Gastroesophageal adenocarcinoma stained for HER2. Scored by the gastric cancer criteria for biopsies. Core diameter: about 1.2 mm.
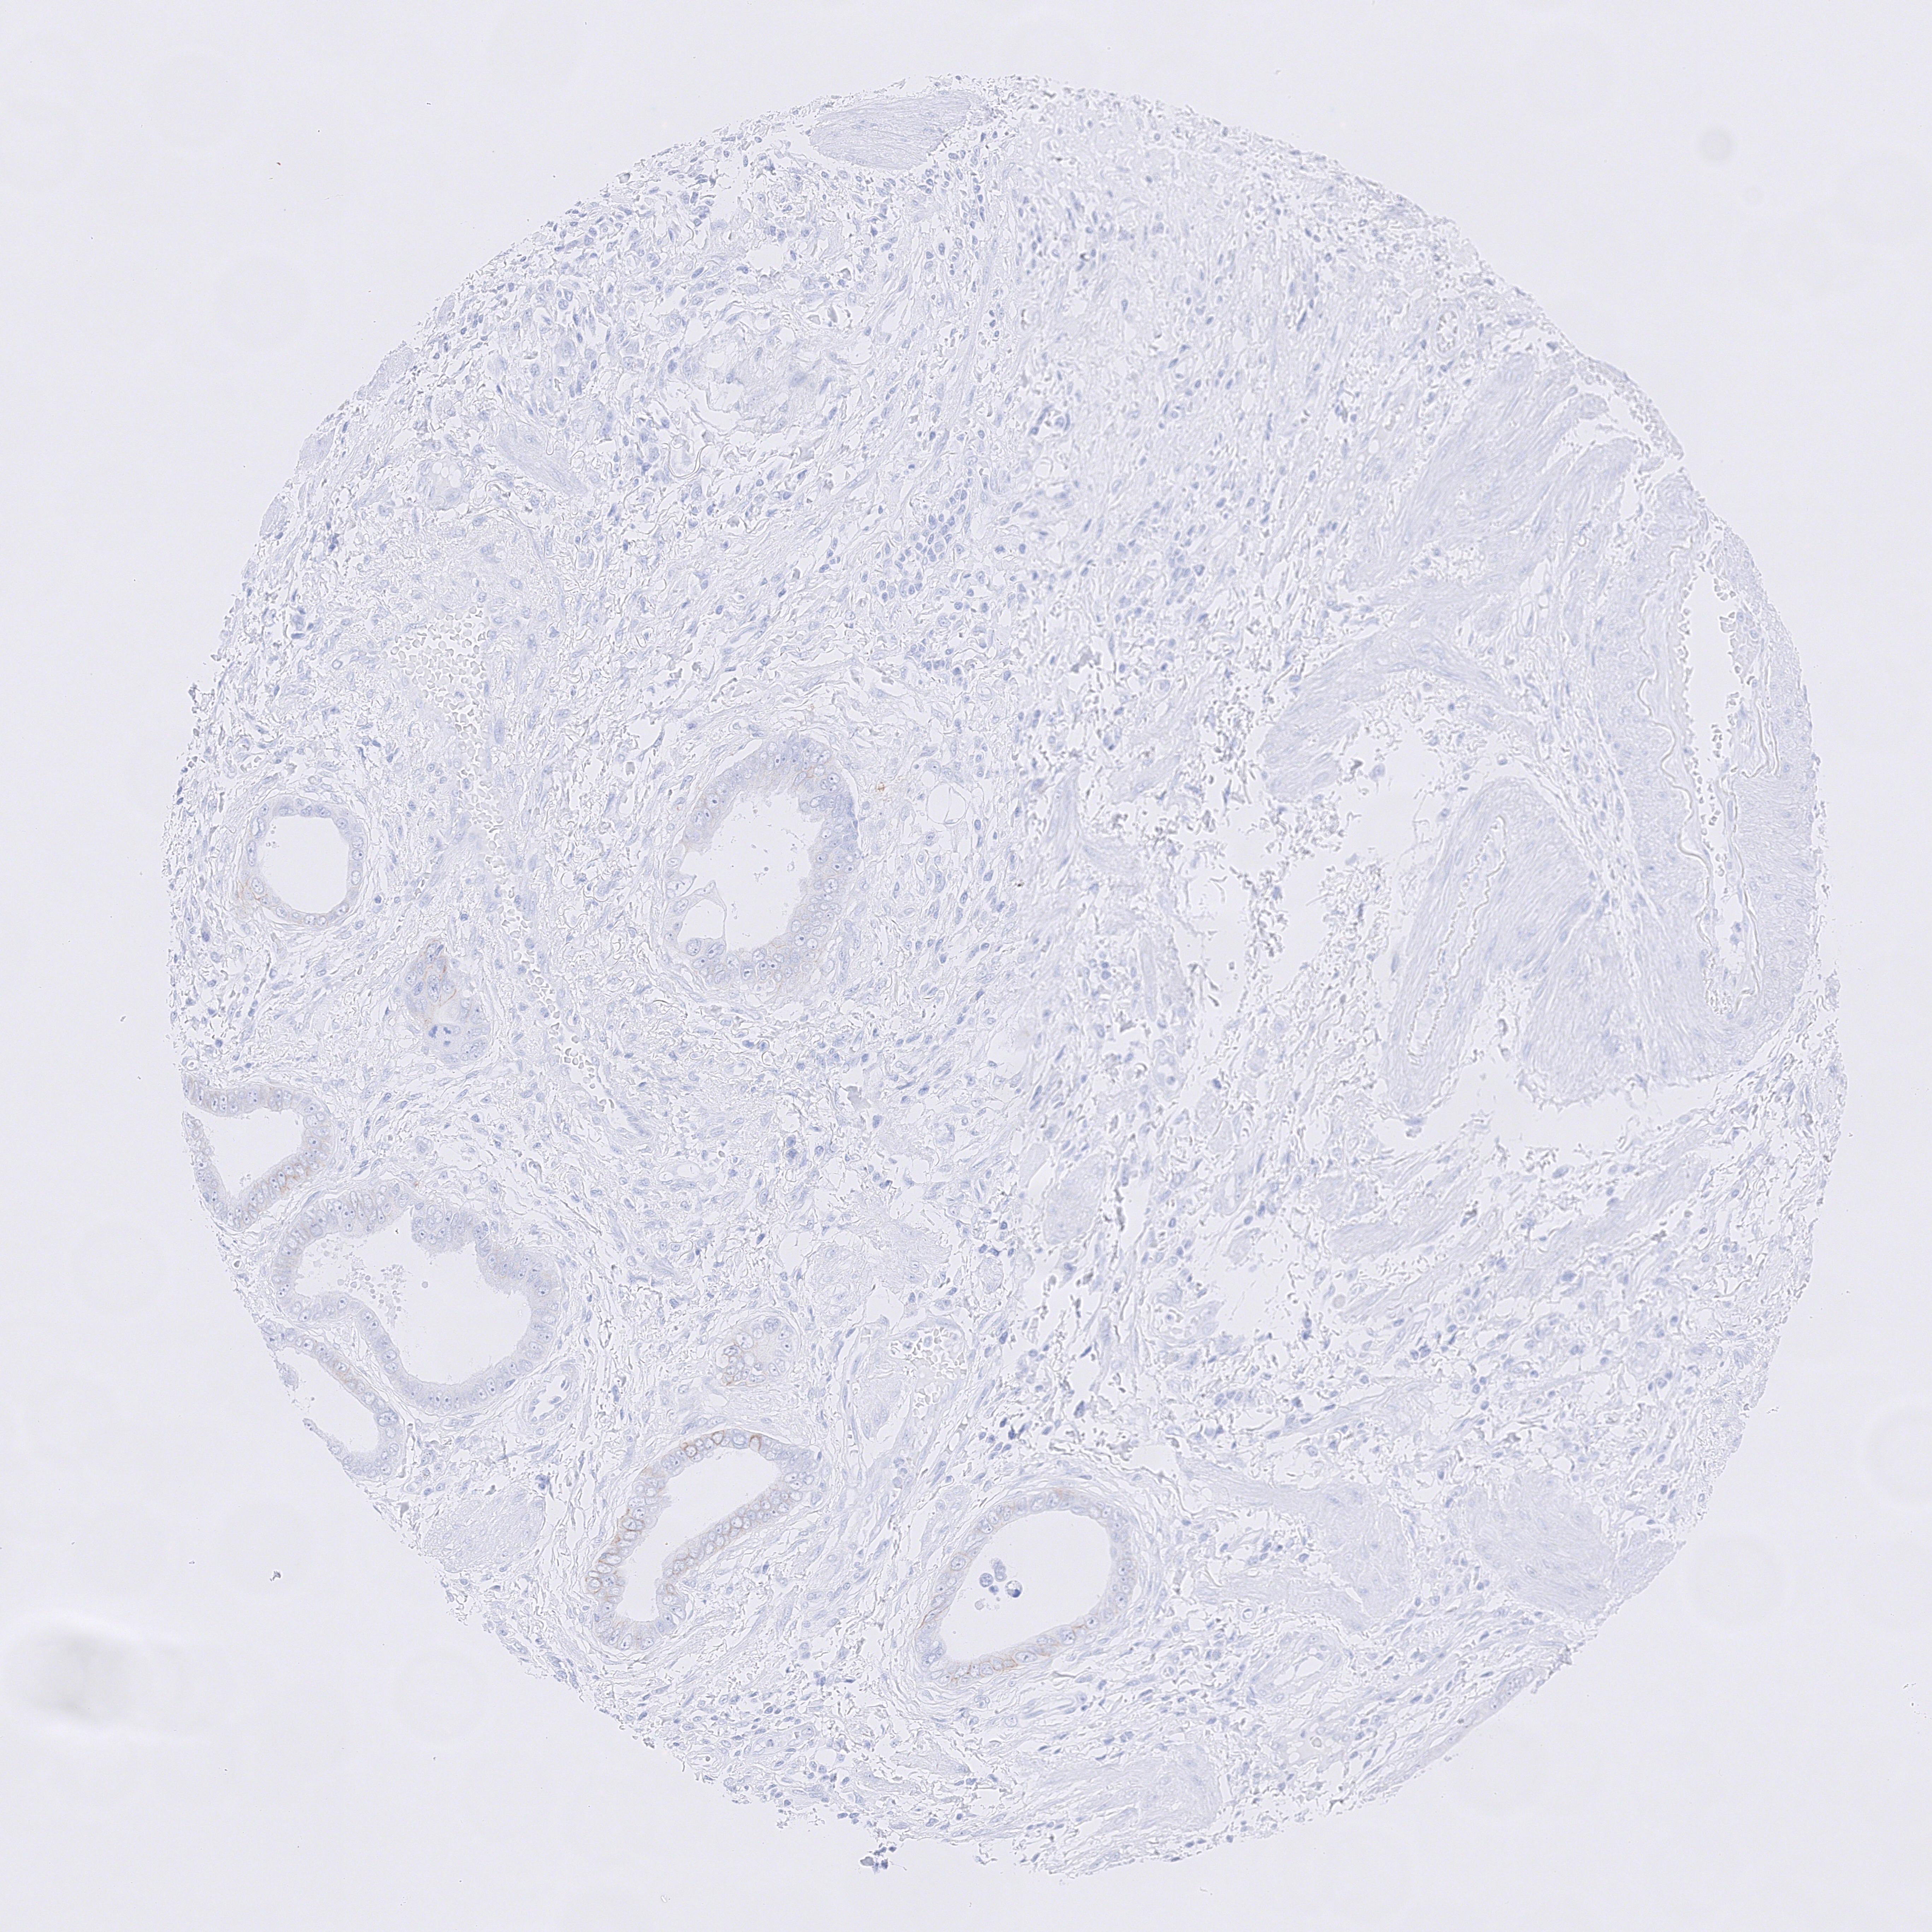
Score 0, which is negative.